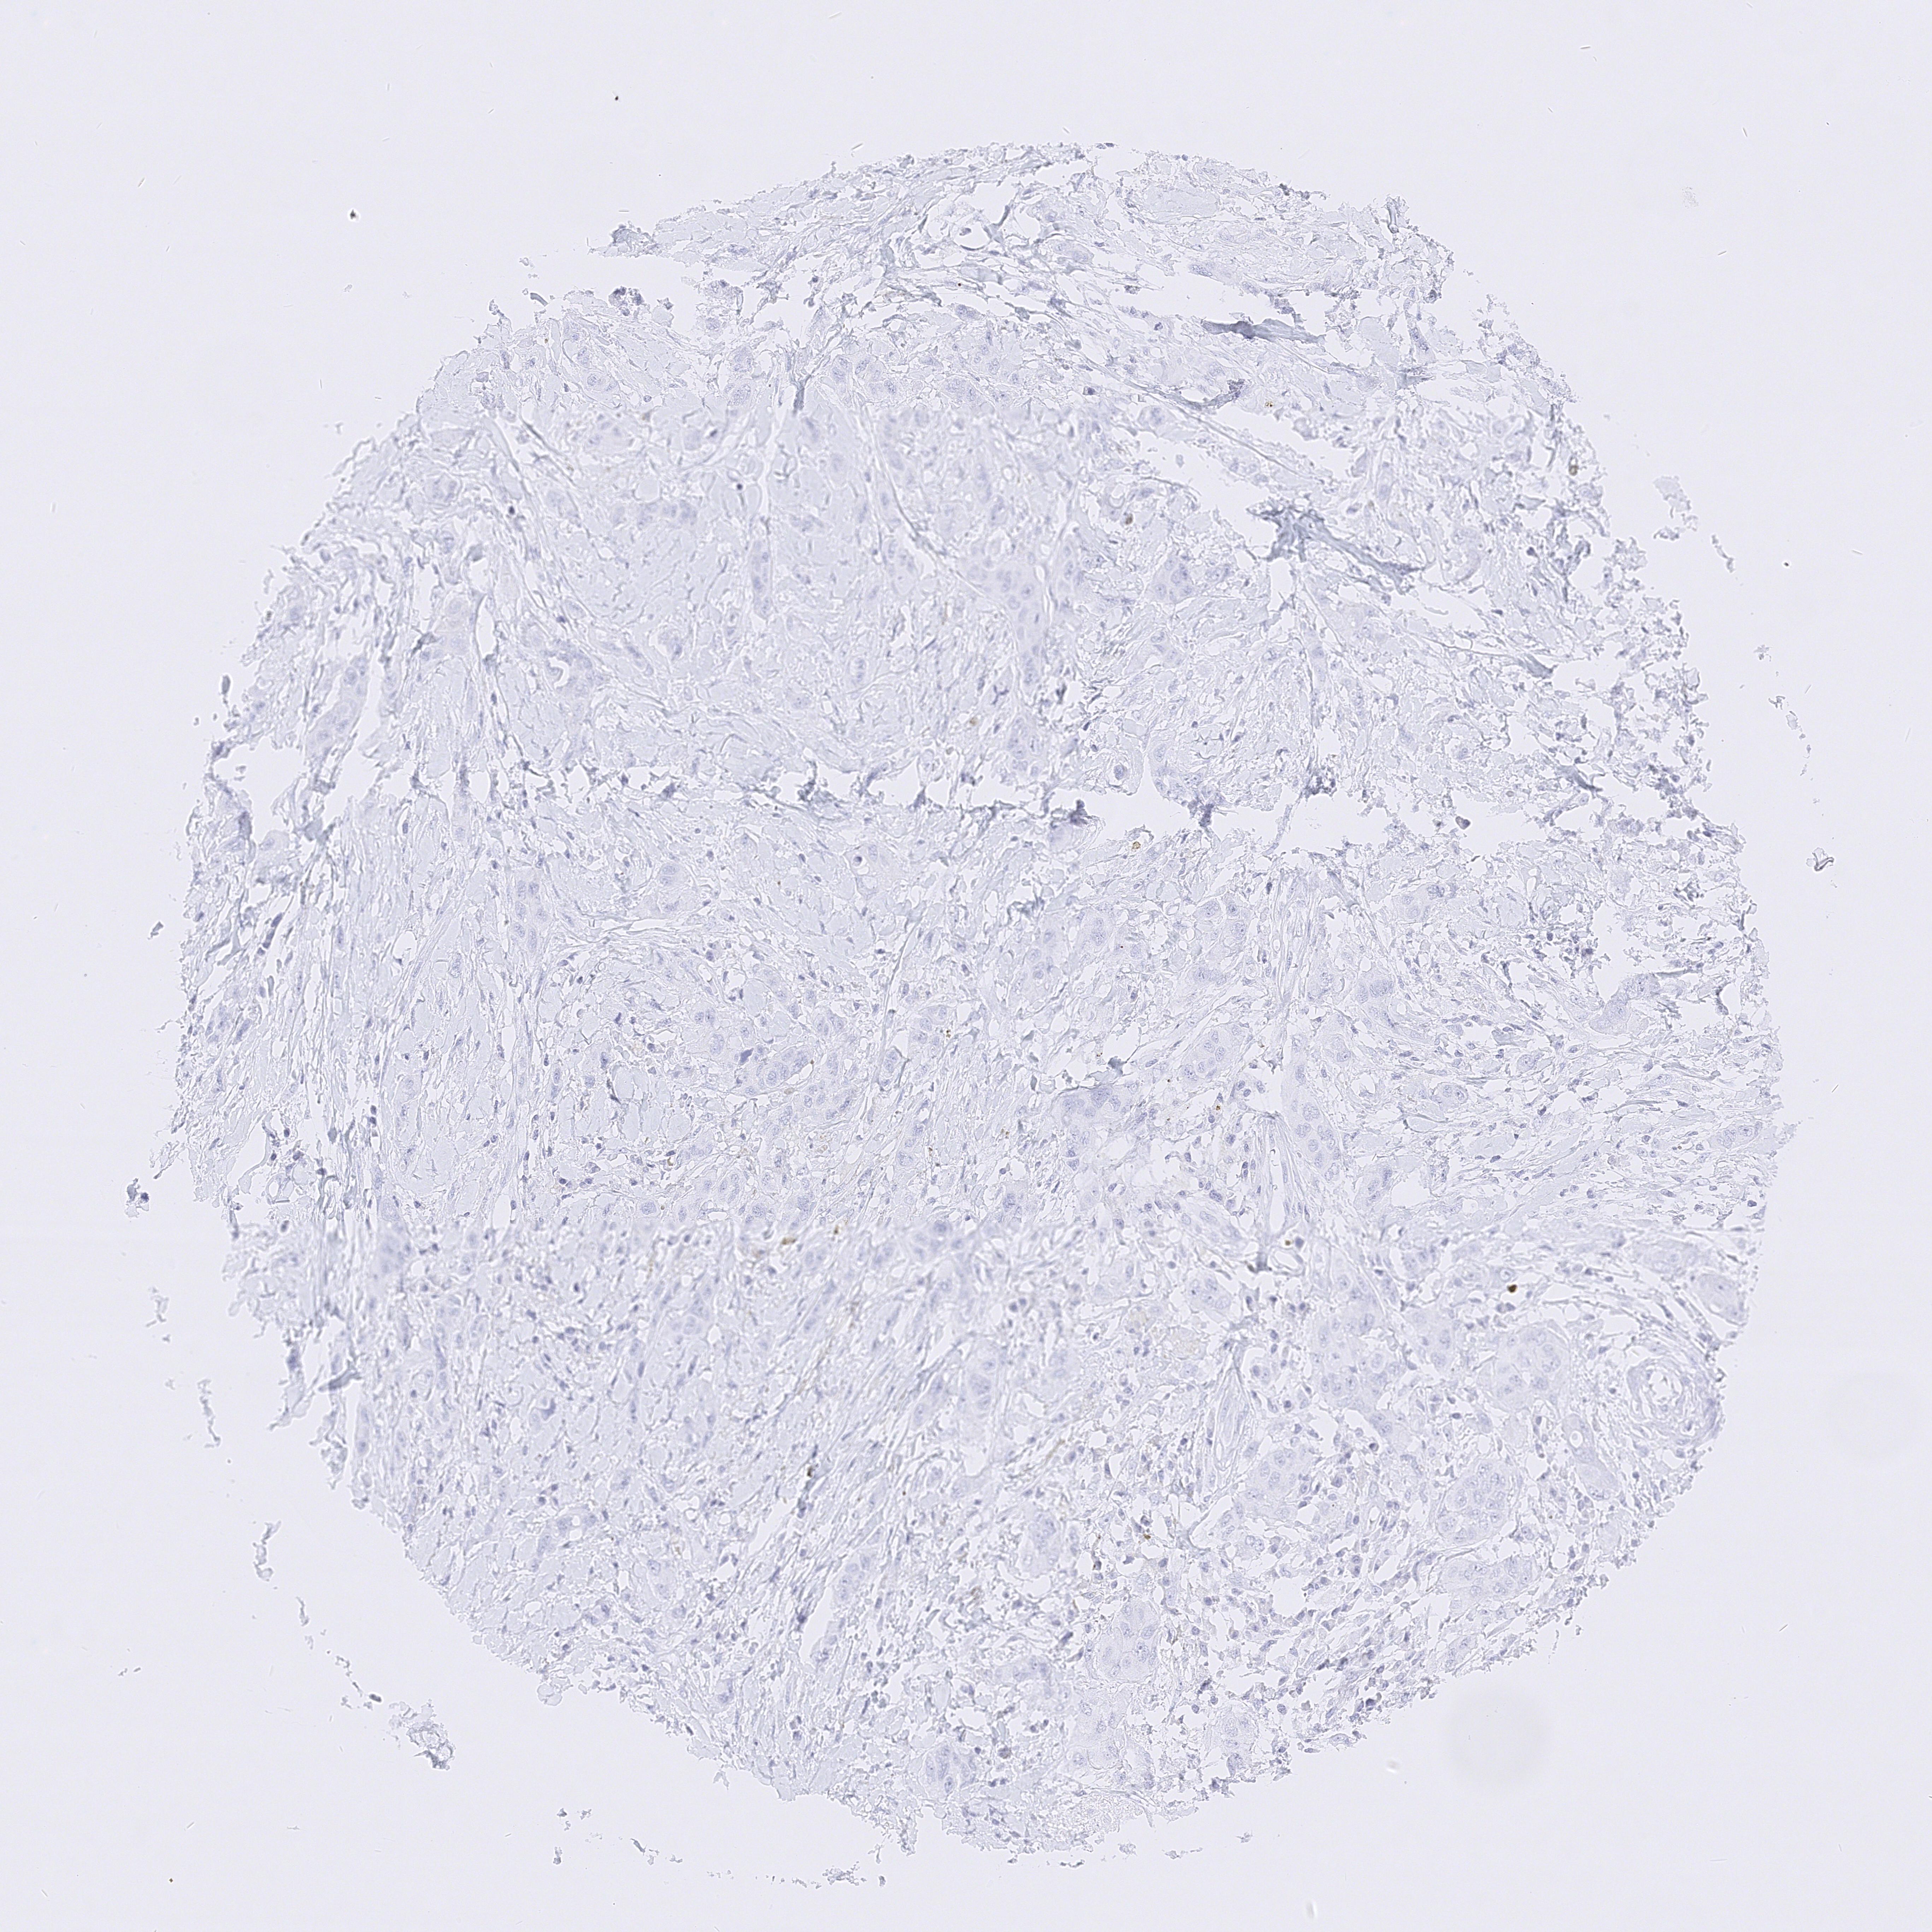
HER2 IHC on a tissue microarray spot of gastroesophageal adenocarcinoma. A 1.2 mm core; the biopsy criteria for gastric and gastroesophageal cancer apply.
HER2 score: 0
Interpretation: negative